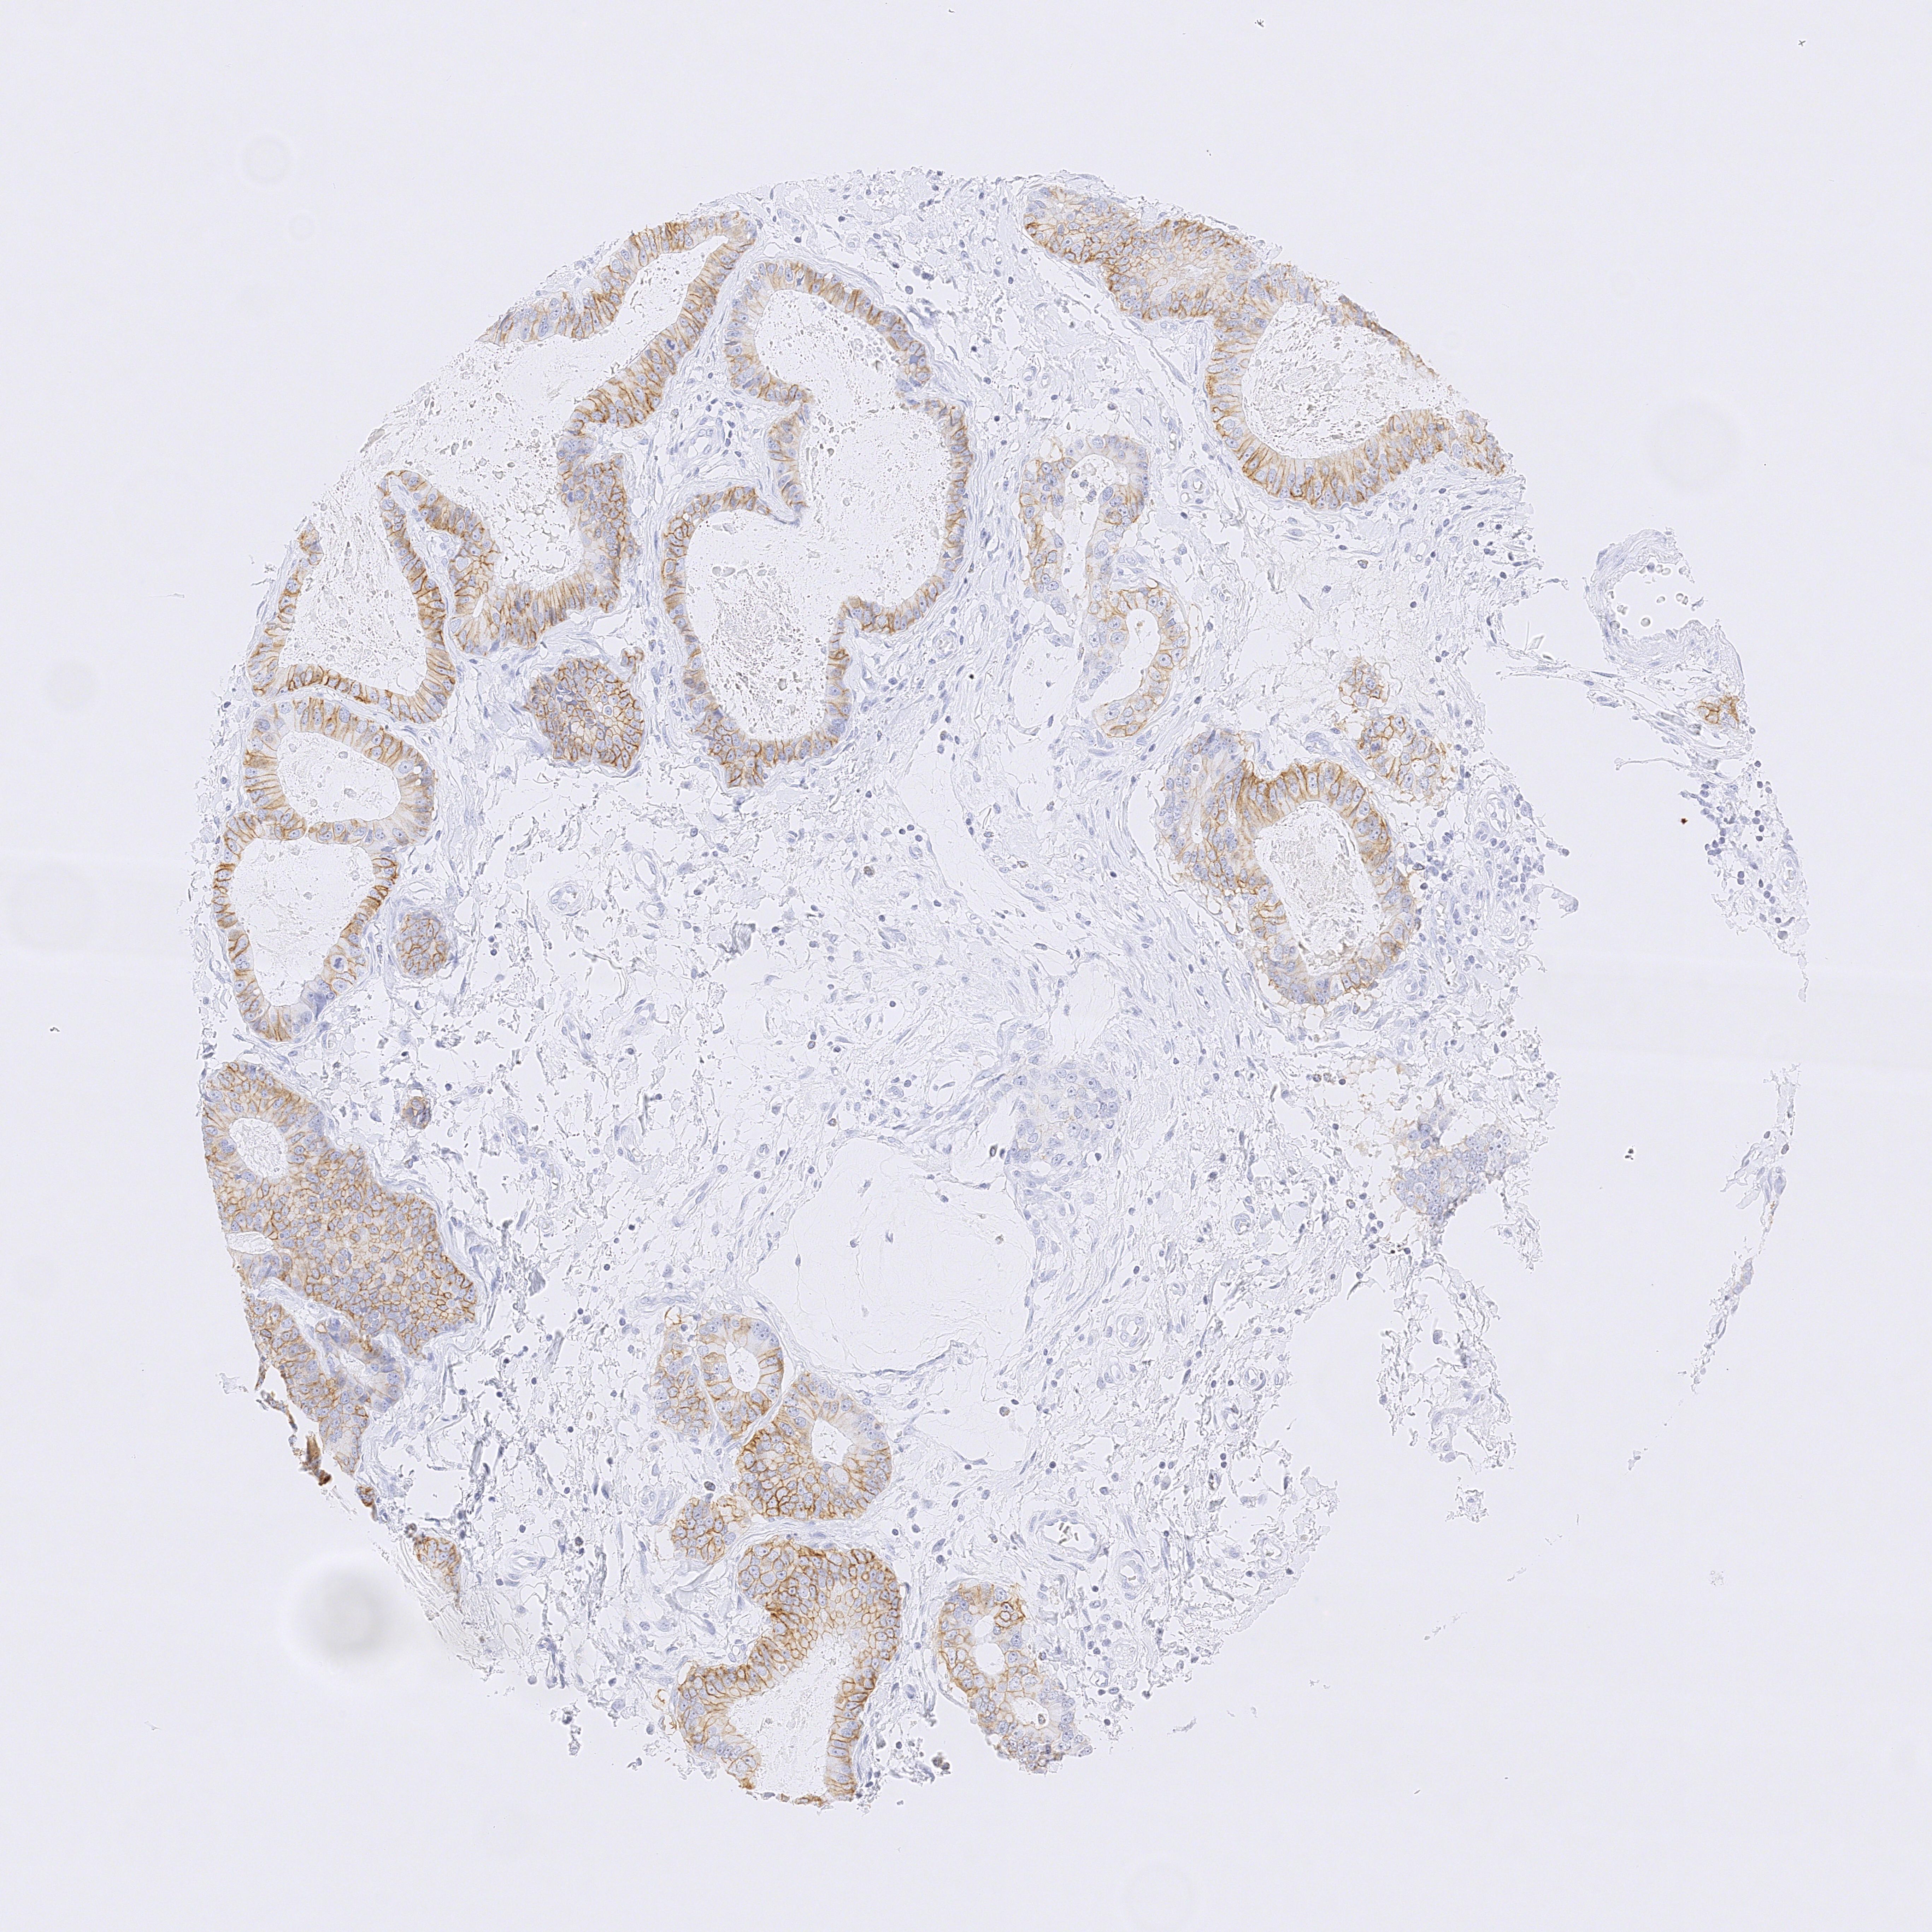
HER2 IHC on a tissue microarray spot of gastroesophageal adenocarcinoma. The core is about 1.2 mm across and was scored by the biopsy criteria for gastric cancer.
IHC score: 3+
Interpretation: positive